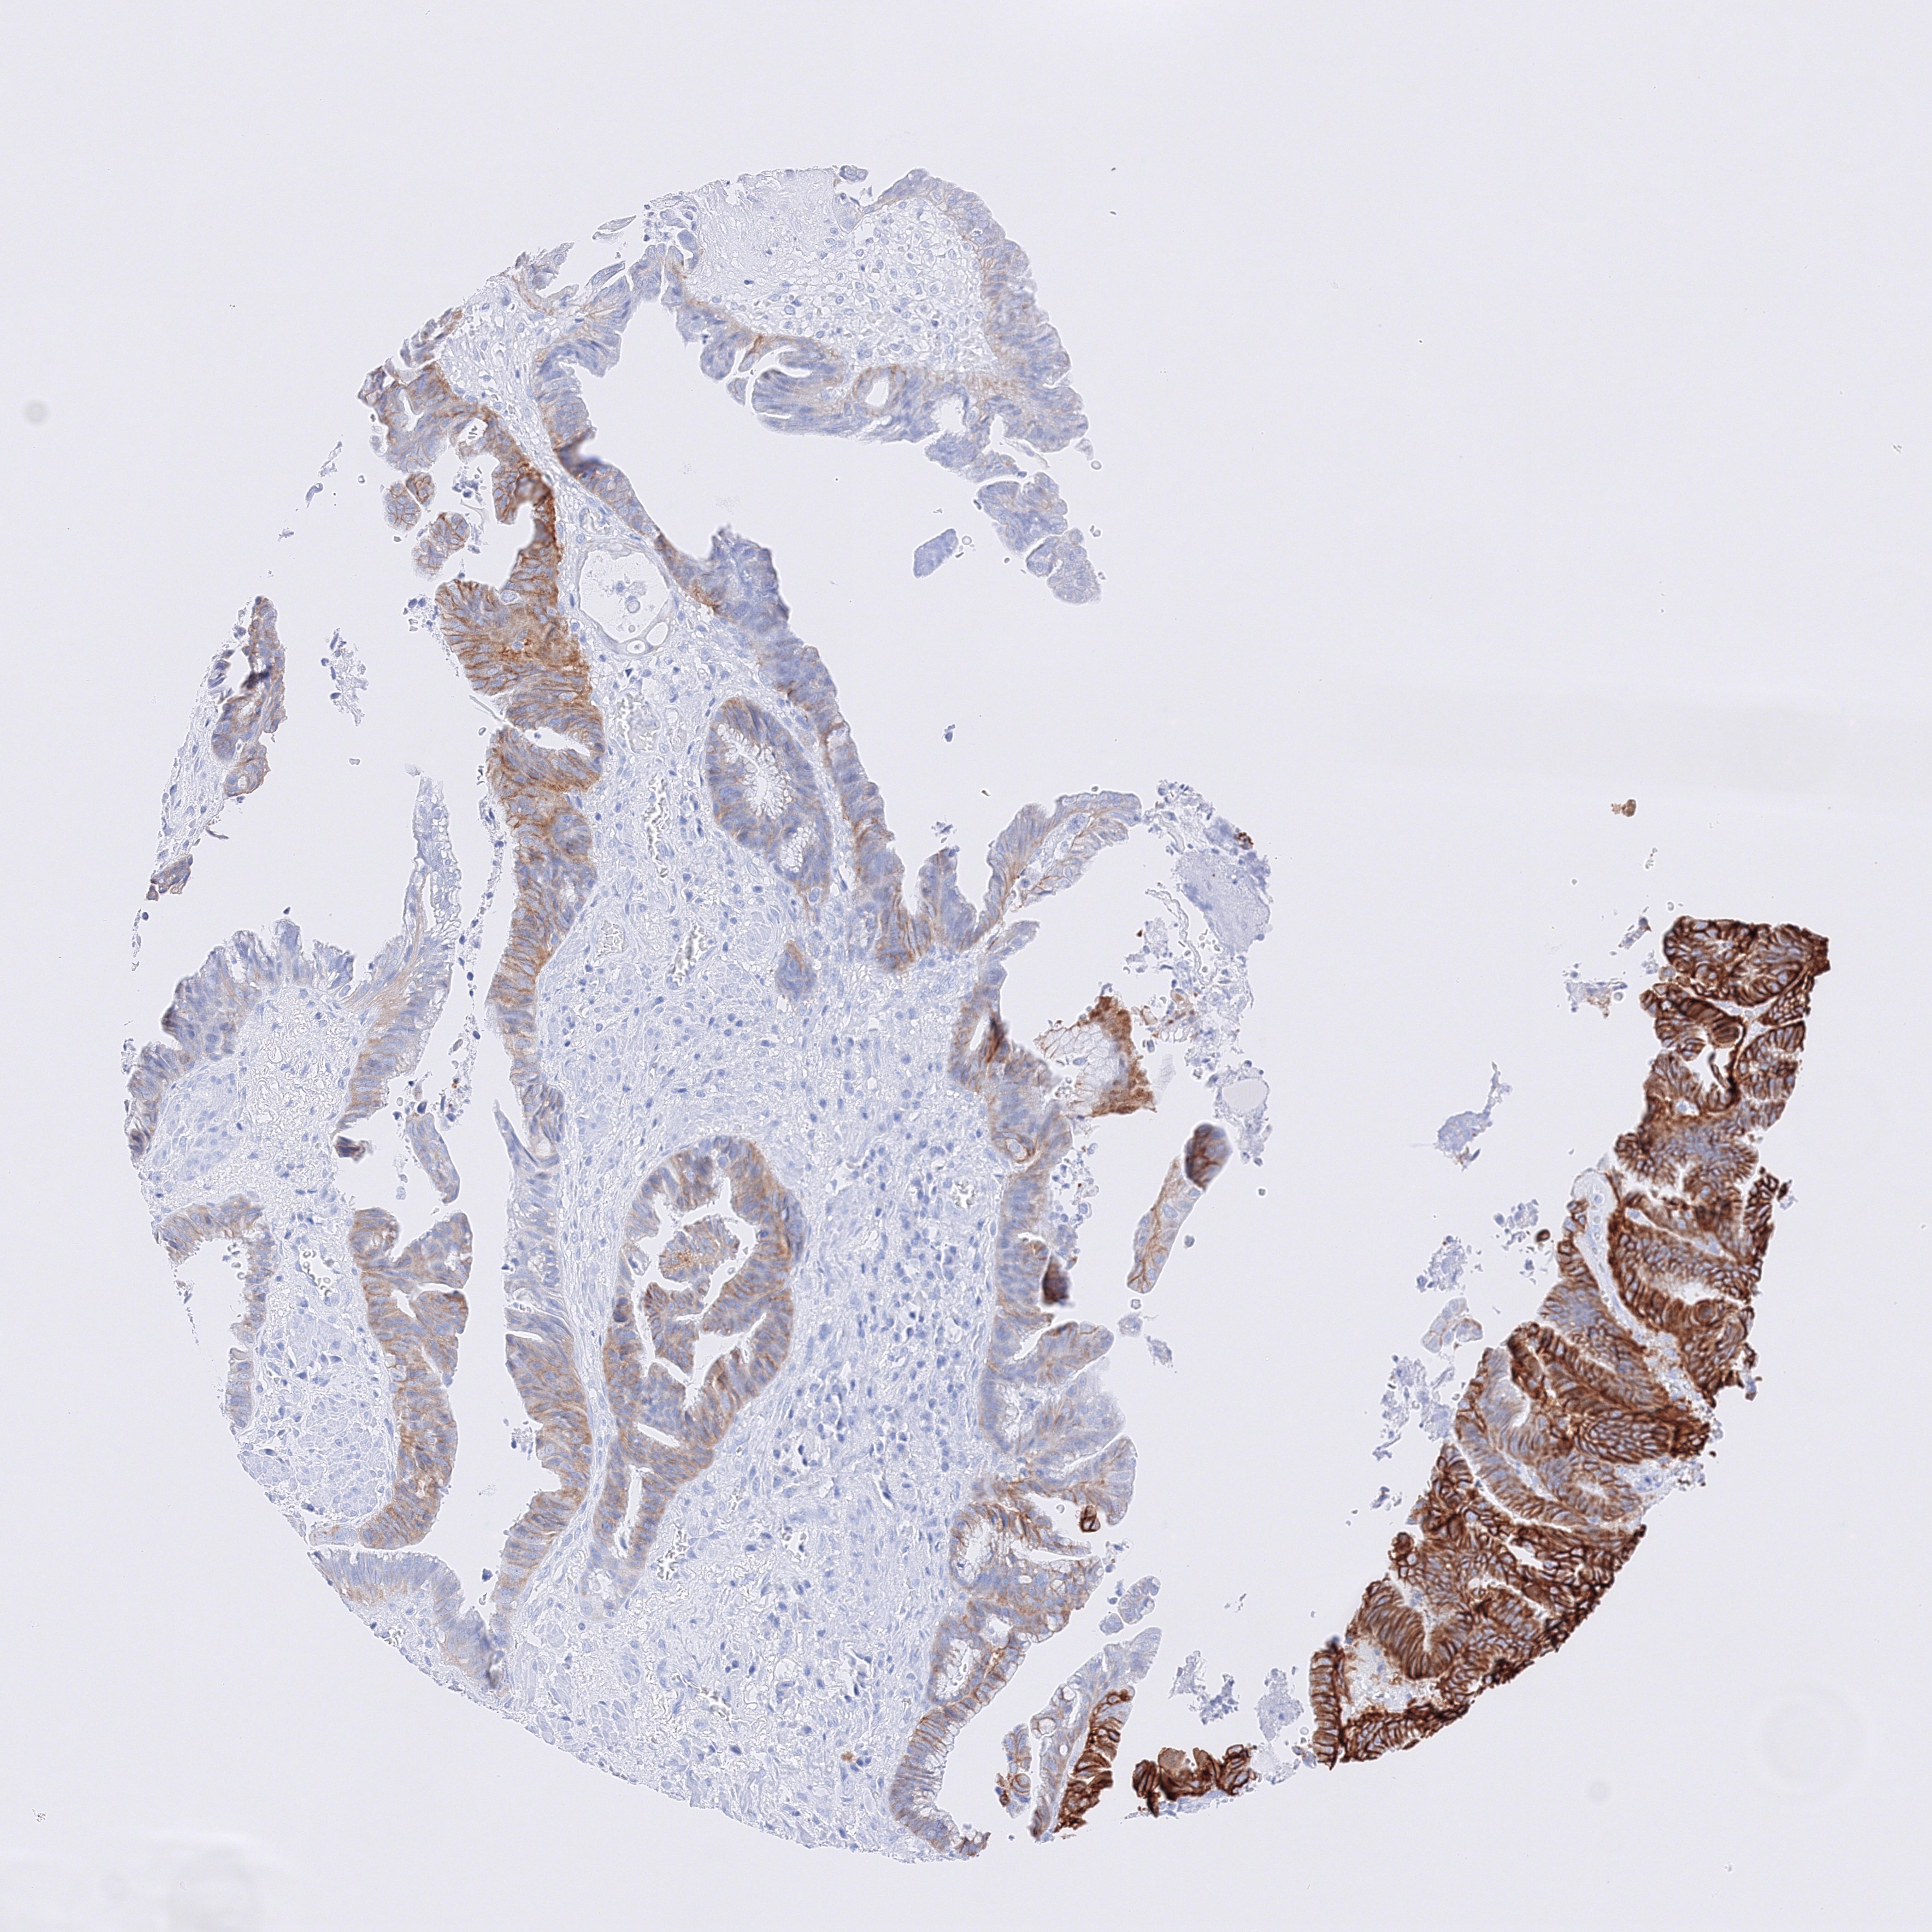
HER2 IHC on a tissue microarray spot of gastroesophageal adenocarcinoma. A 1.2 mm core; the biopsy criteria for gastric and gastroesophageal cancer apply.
IHC score: 3+
Interpretation: positive